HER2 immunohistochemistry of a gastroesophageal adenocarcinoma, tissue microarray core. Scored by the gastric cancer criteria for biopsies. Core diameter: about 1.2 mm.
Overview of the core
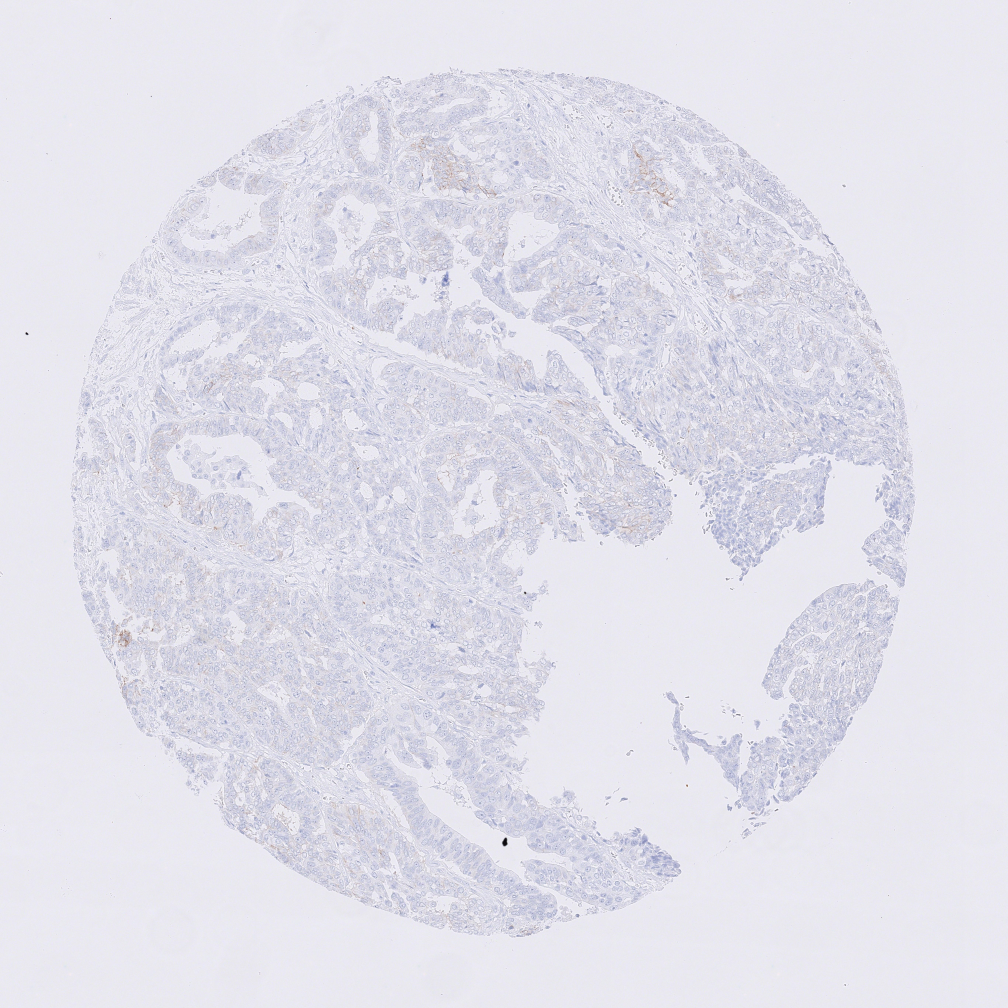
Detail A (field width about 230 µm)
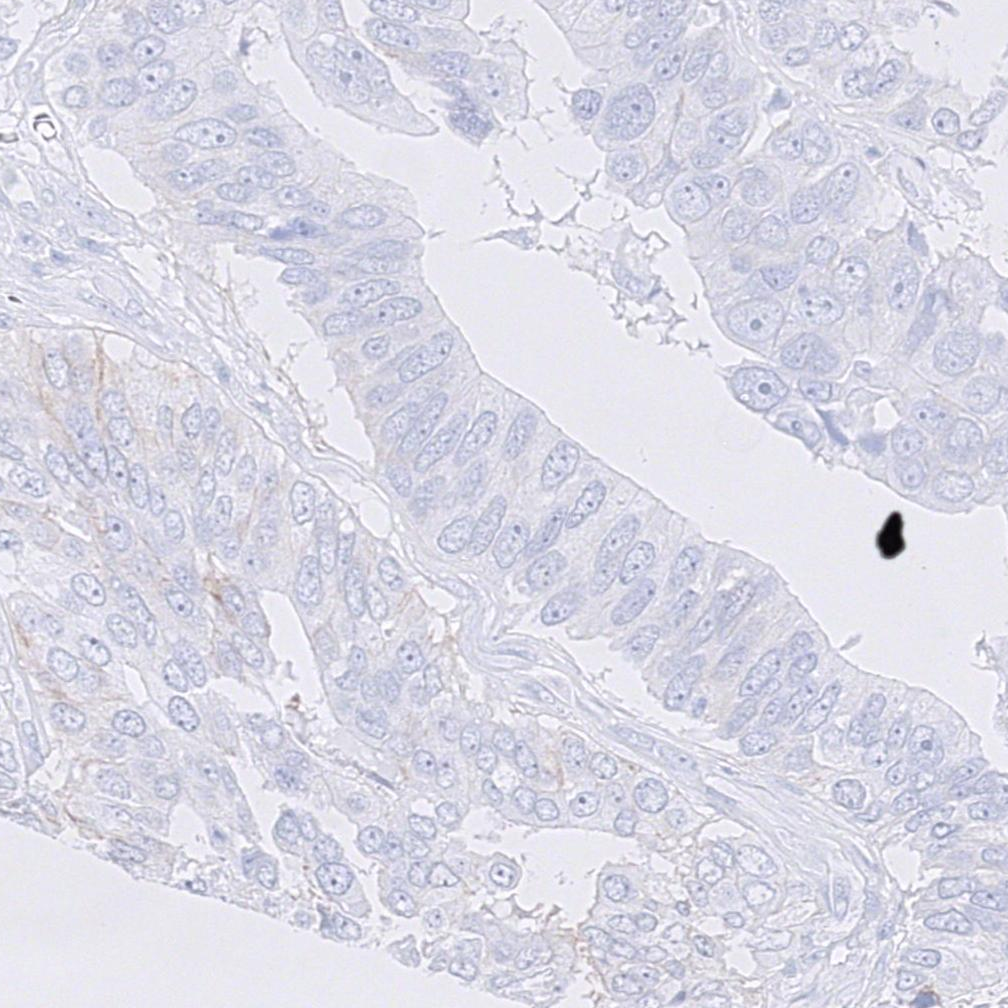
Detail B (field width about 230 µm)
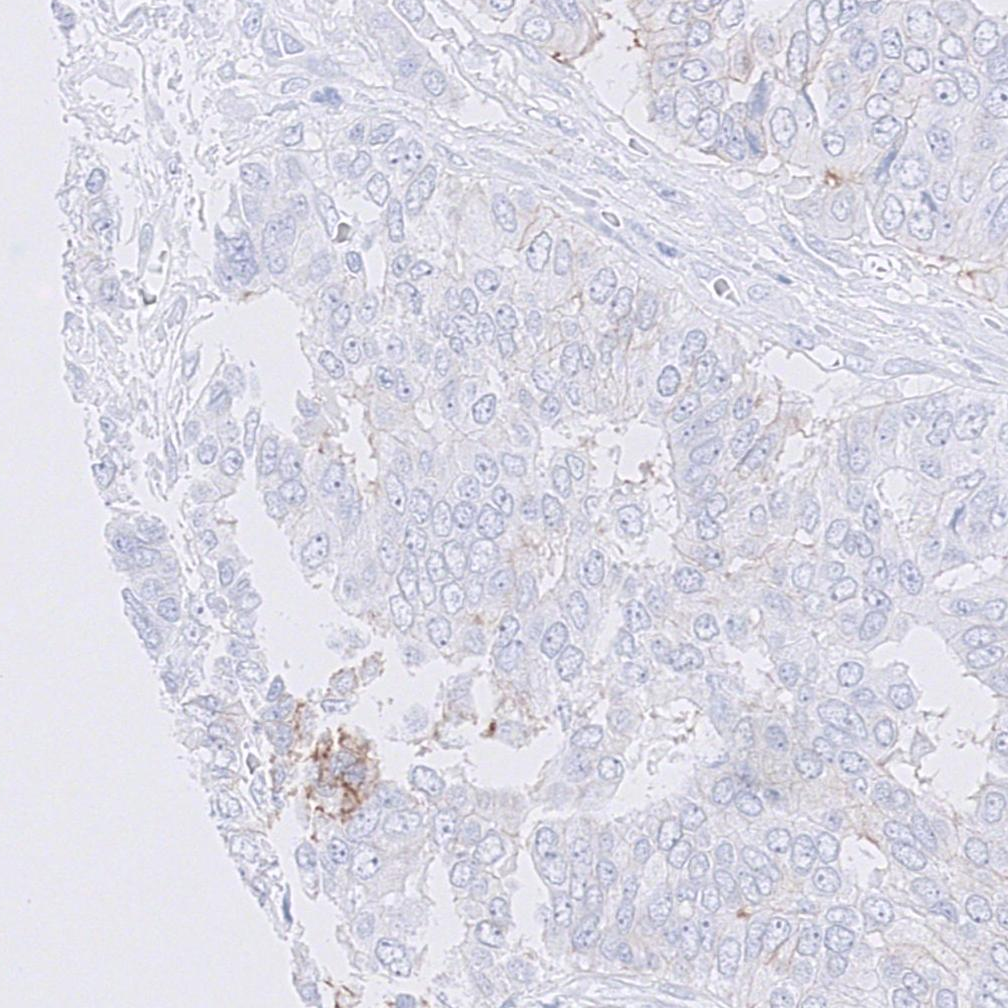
HER2 IHC score: 1+
Interpretation: negative